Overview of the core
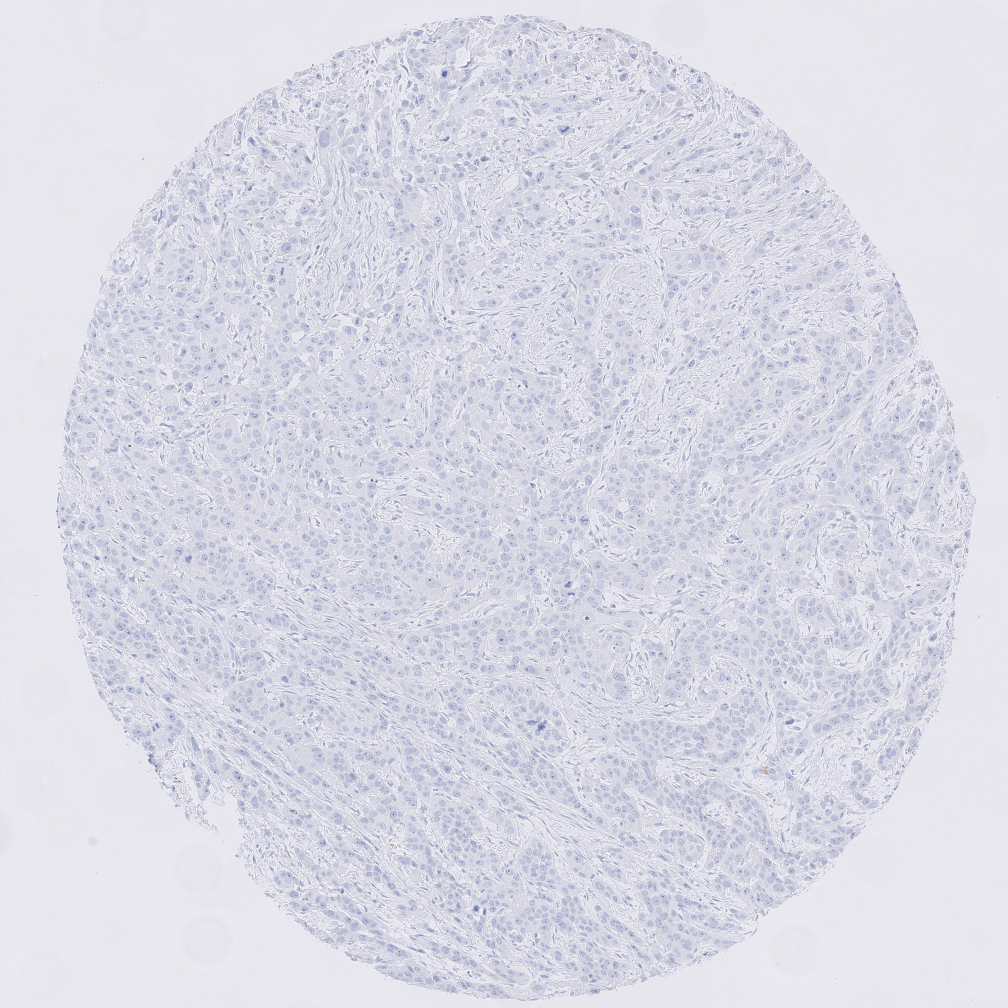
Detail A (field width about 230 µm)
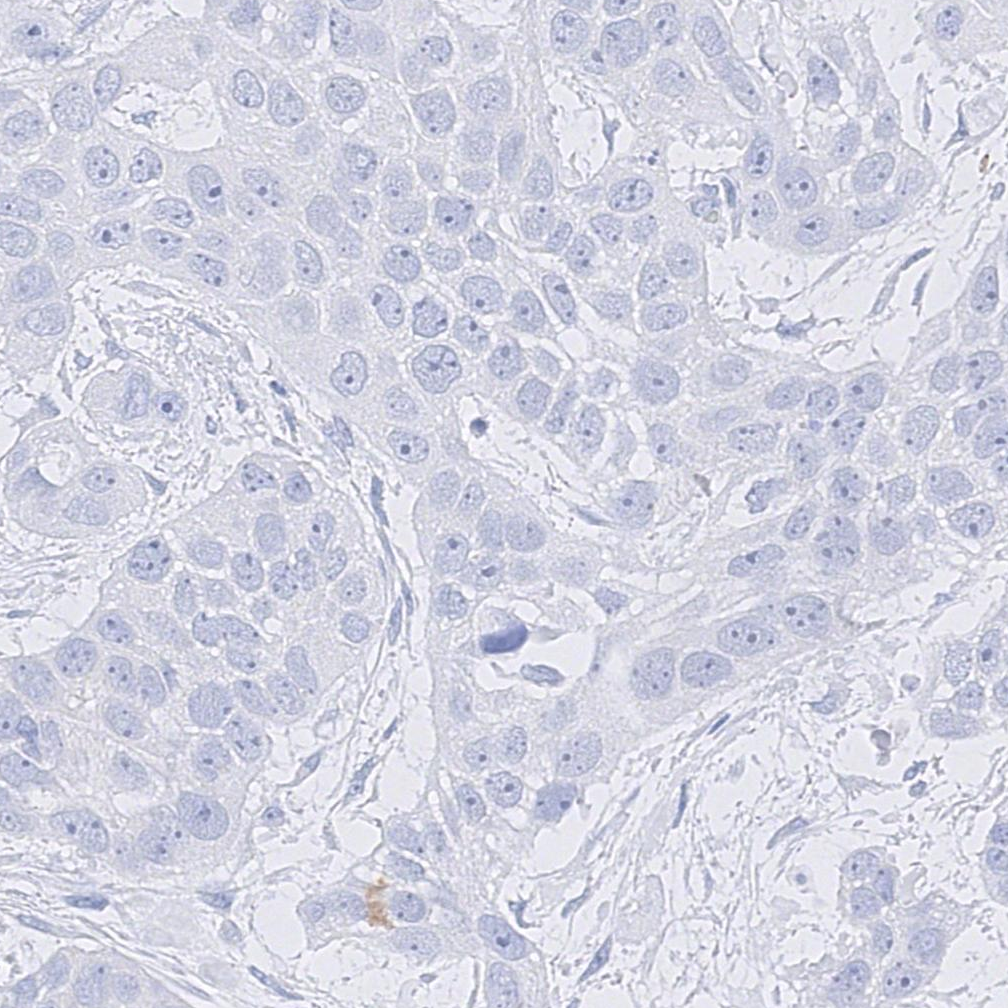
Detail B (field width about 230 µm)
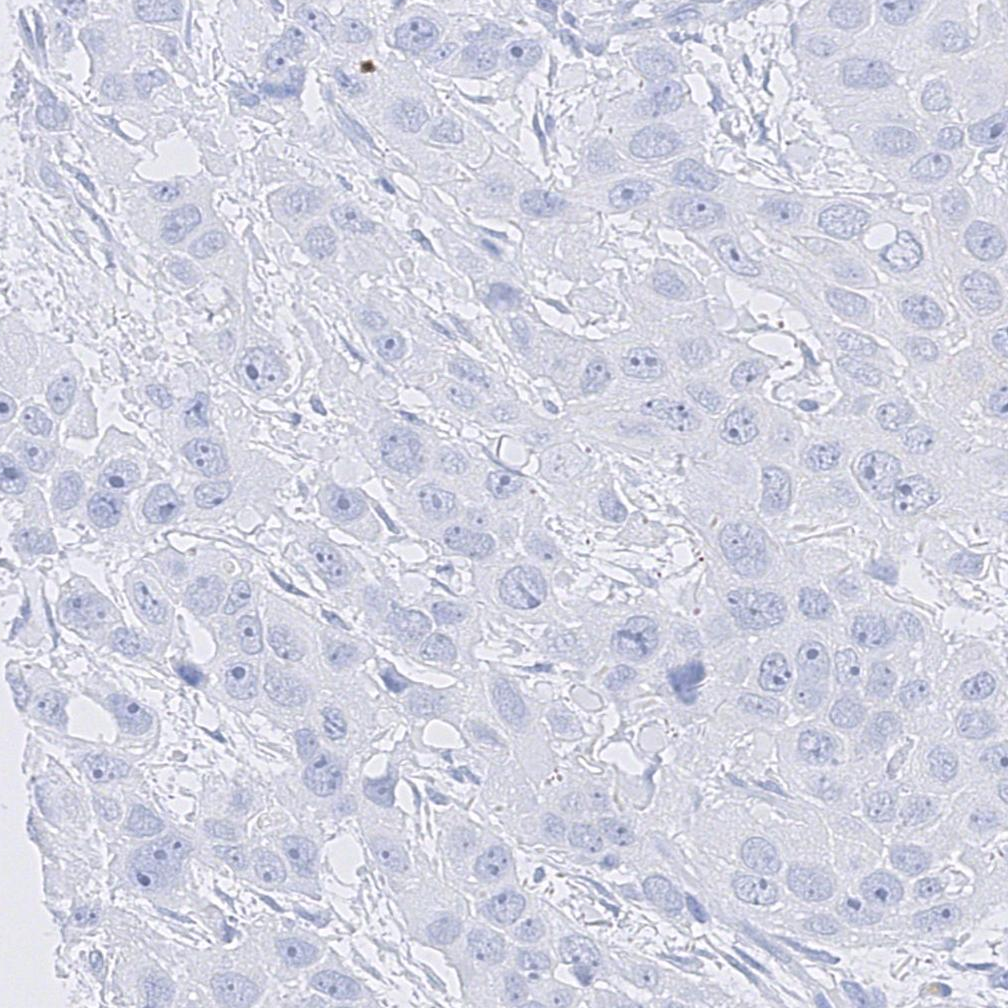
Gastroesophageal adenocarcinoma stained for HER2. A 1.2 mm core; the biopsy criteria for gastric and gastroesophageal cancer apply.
HER2 status: negative